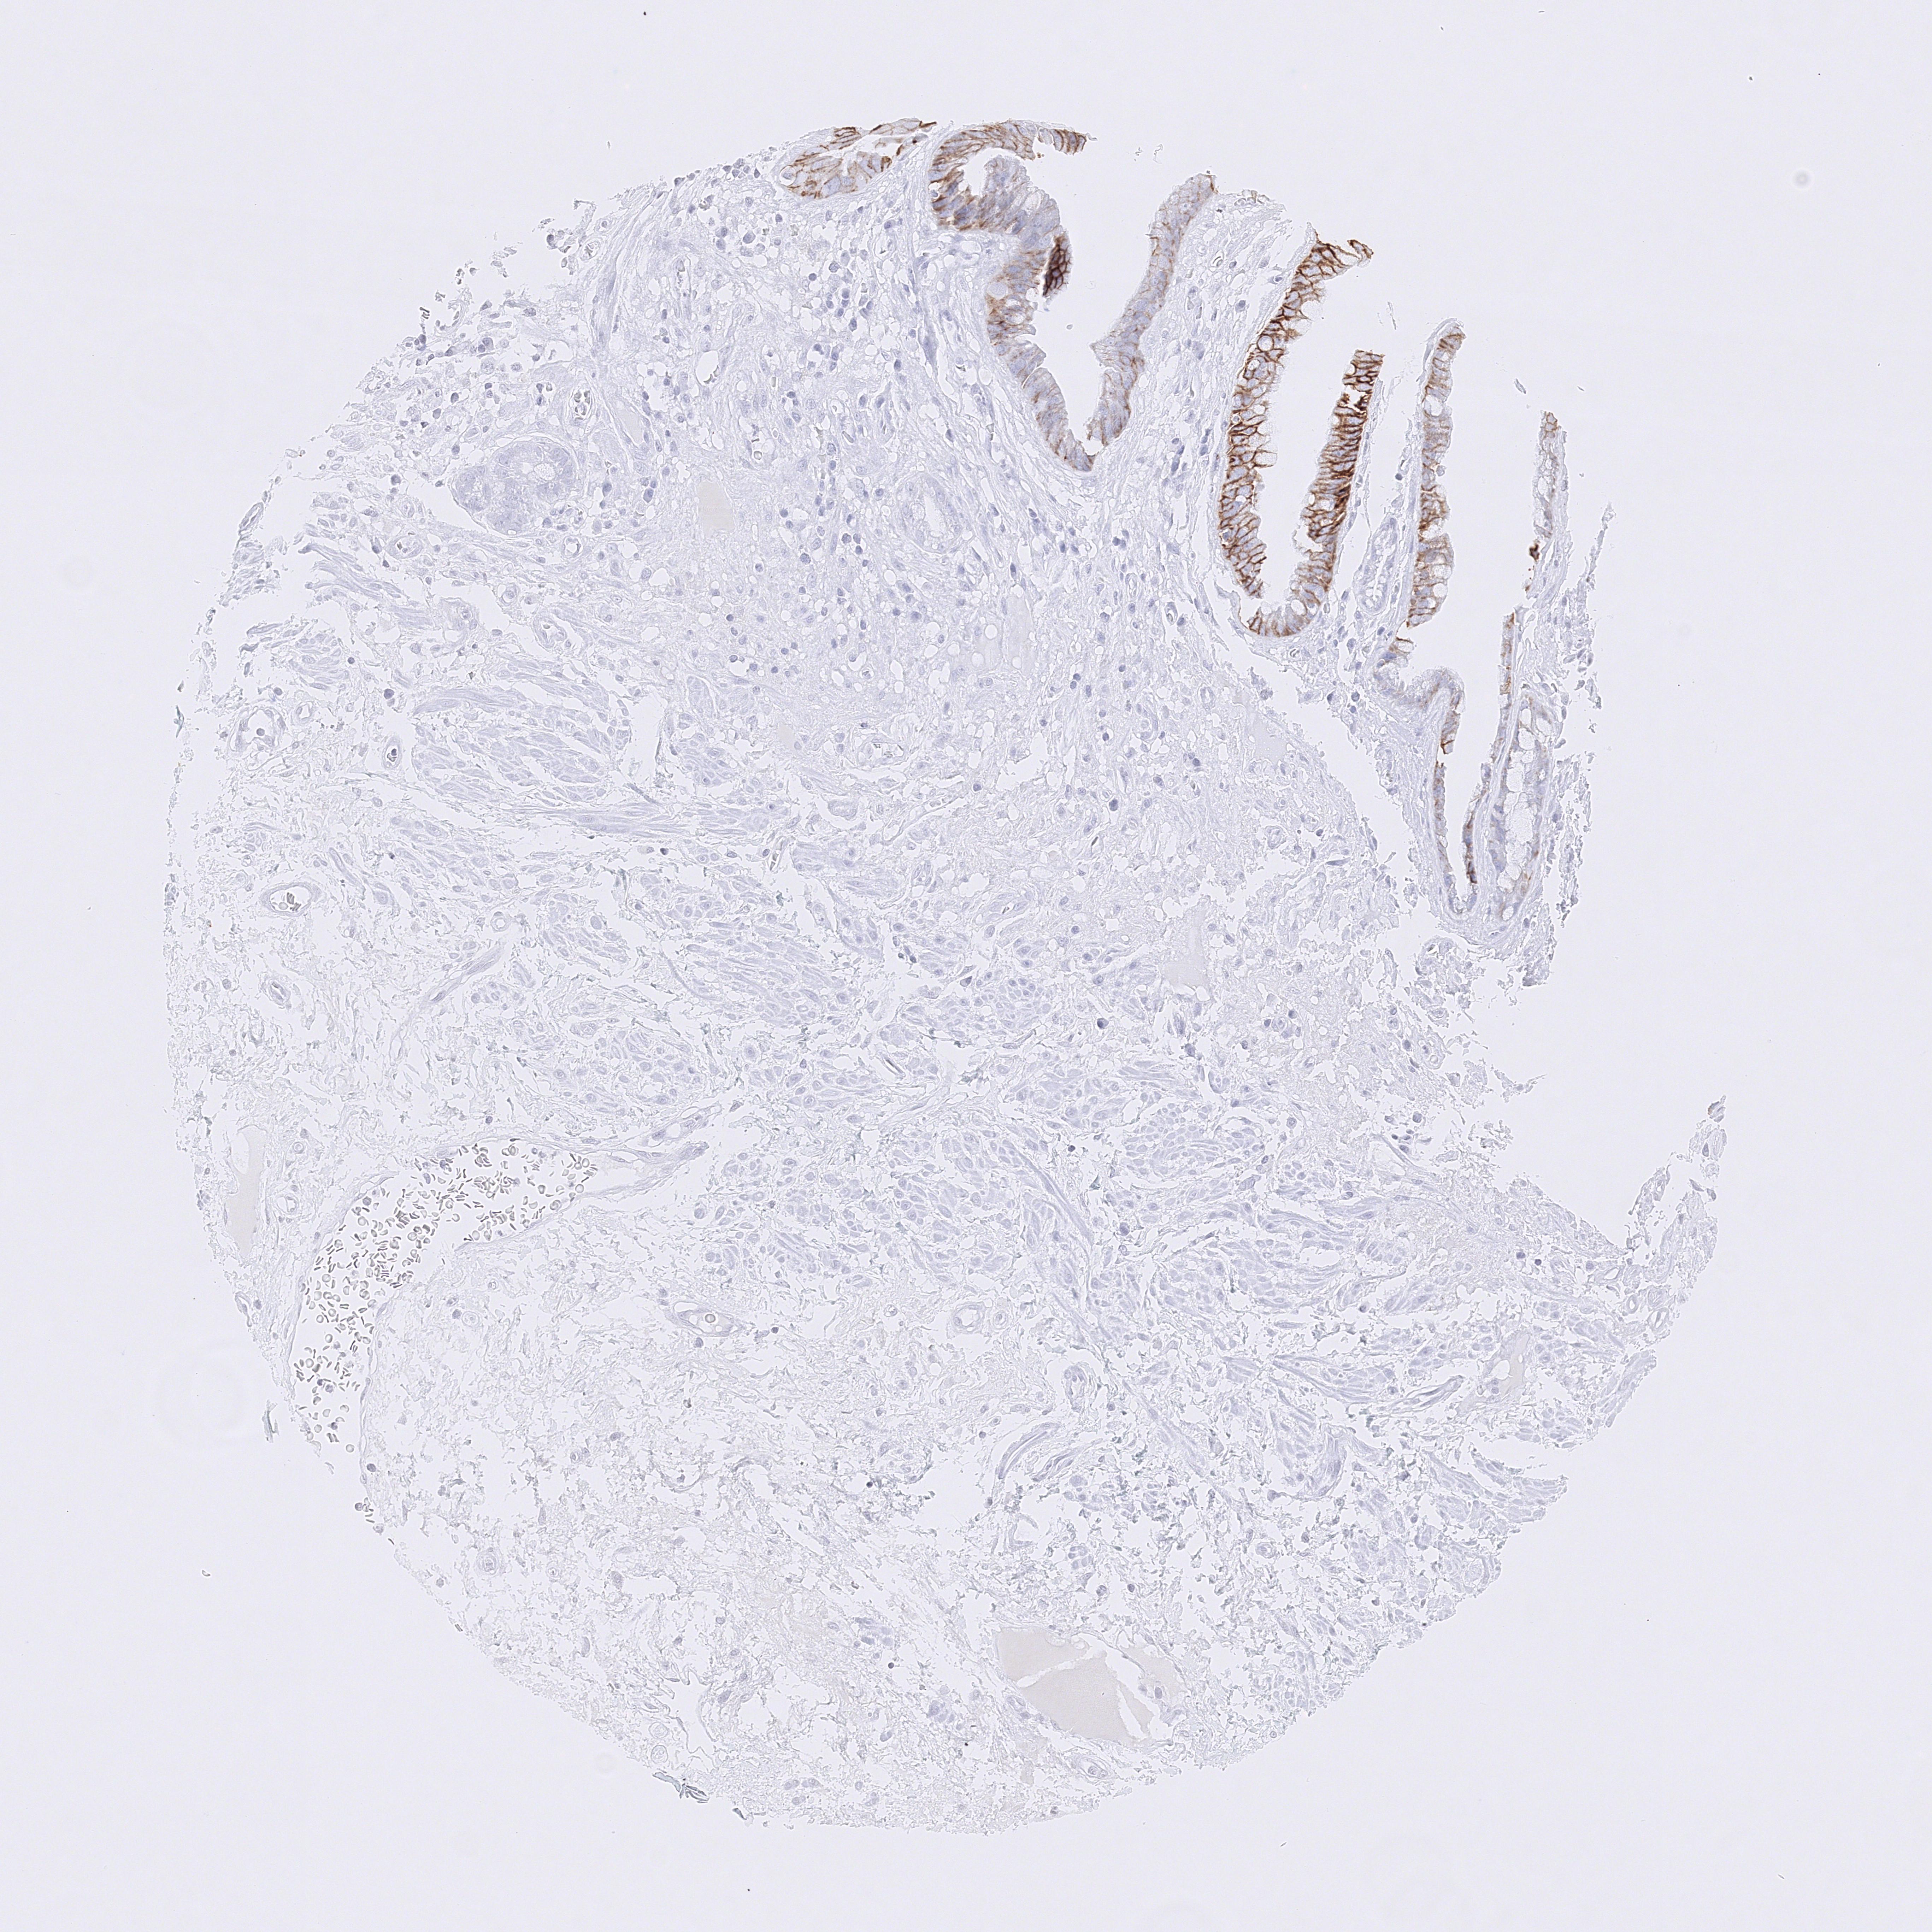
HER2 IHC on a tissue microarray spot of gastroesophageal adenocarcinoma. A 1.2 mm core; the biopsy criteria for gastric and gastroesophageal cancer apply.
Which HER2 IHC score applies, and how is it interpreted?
HER2 IHC score 2+, equivocal.
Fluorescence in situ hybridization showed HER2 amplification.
IHC 2+ with this result gives a final HER2 status of positive.